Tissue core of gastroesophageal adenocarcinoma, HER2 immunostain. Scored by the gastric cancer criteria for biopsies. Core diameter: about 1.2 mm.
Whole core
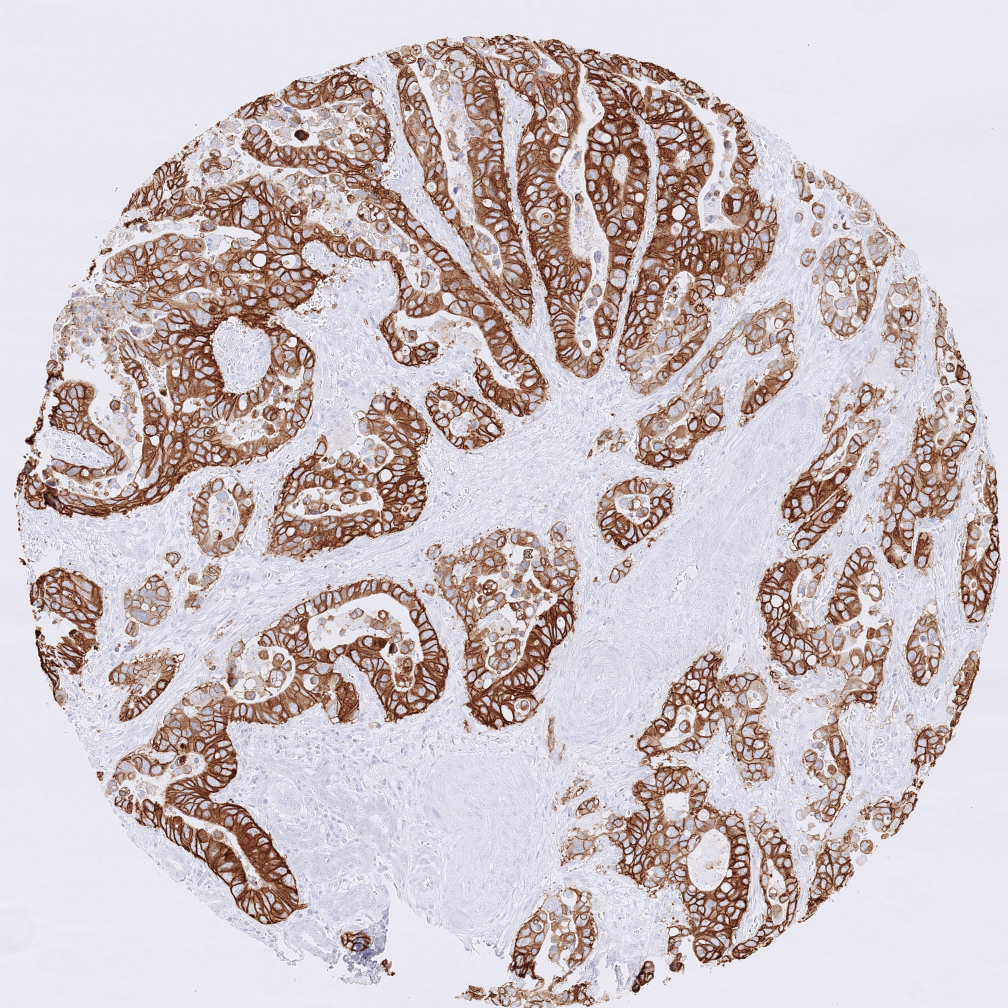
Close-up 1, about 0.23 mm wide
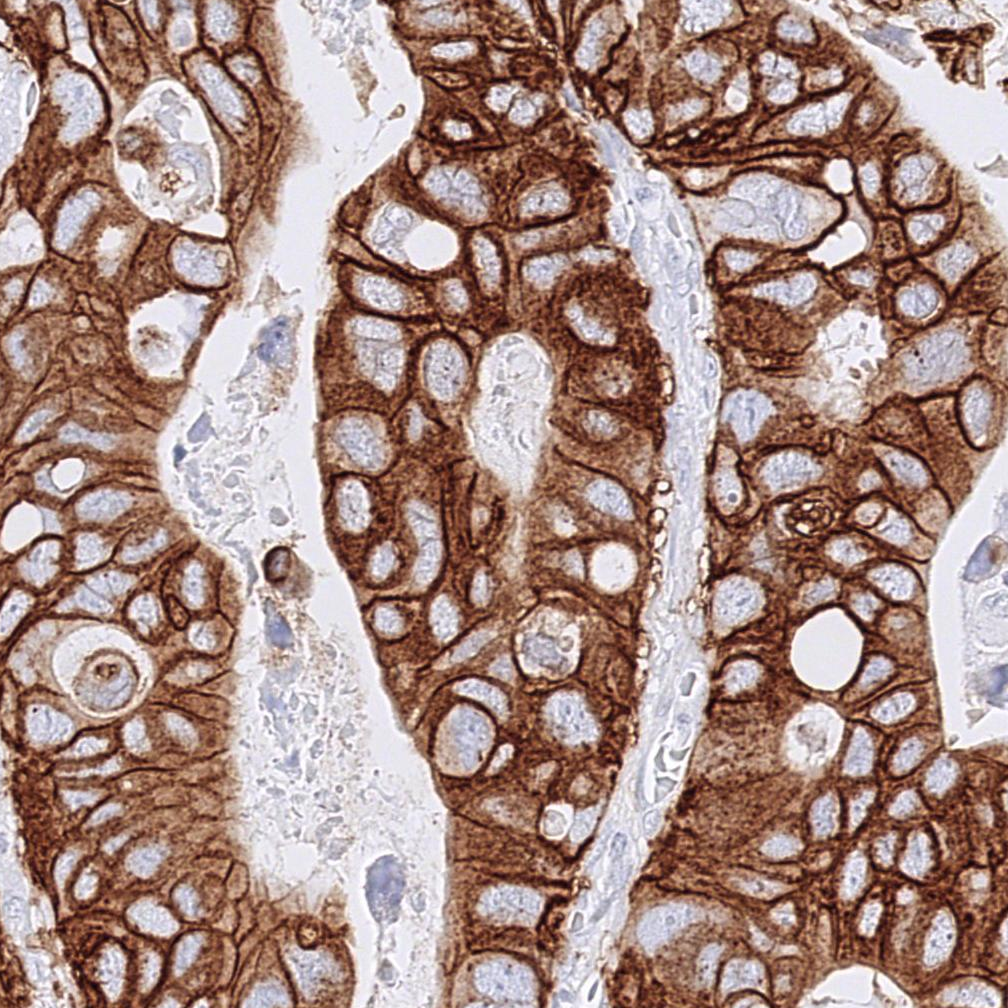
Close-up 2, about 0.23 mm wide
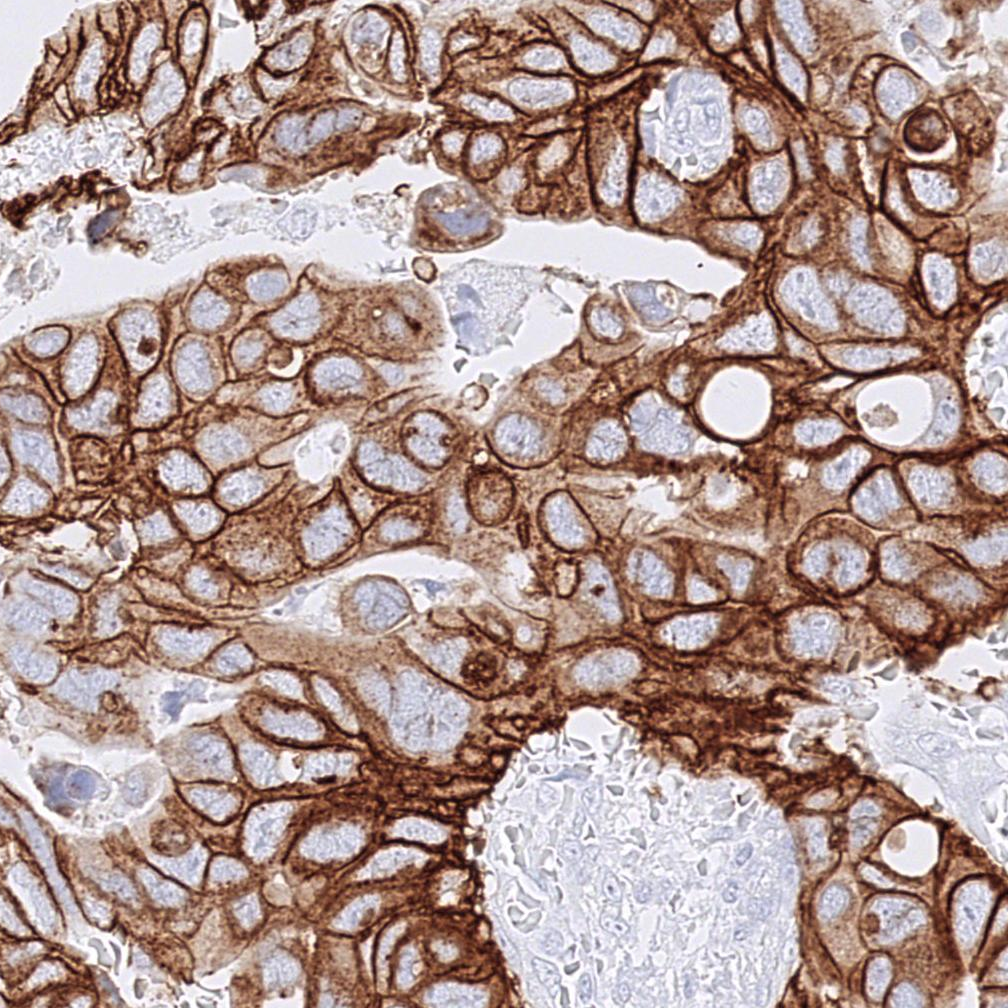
IHC score: 3+
Interpretation: positive